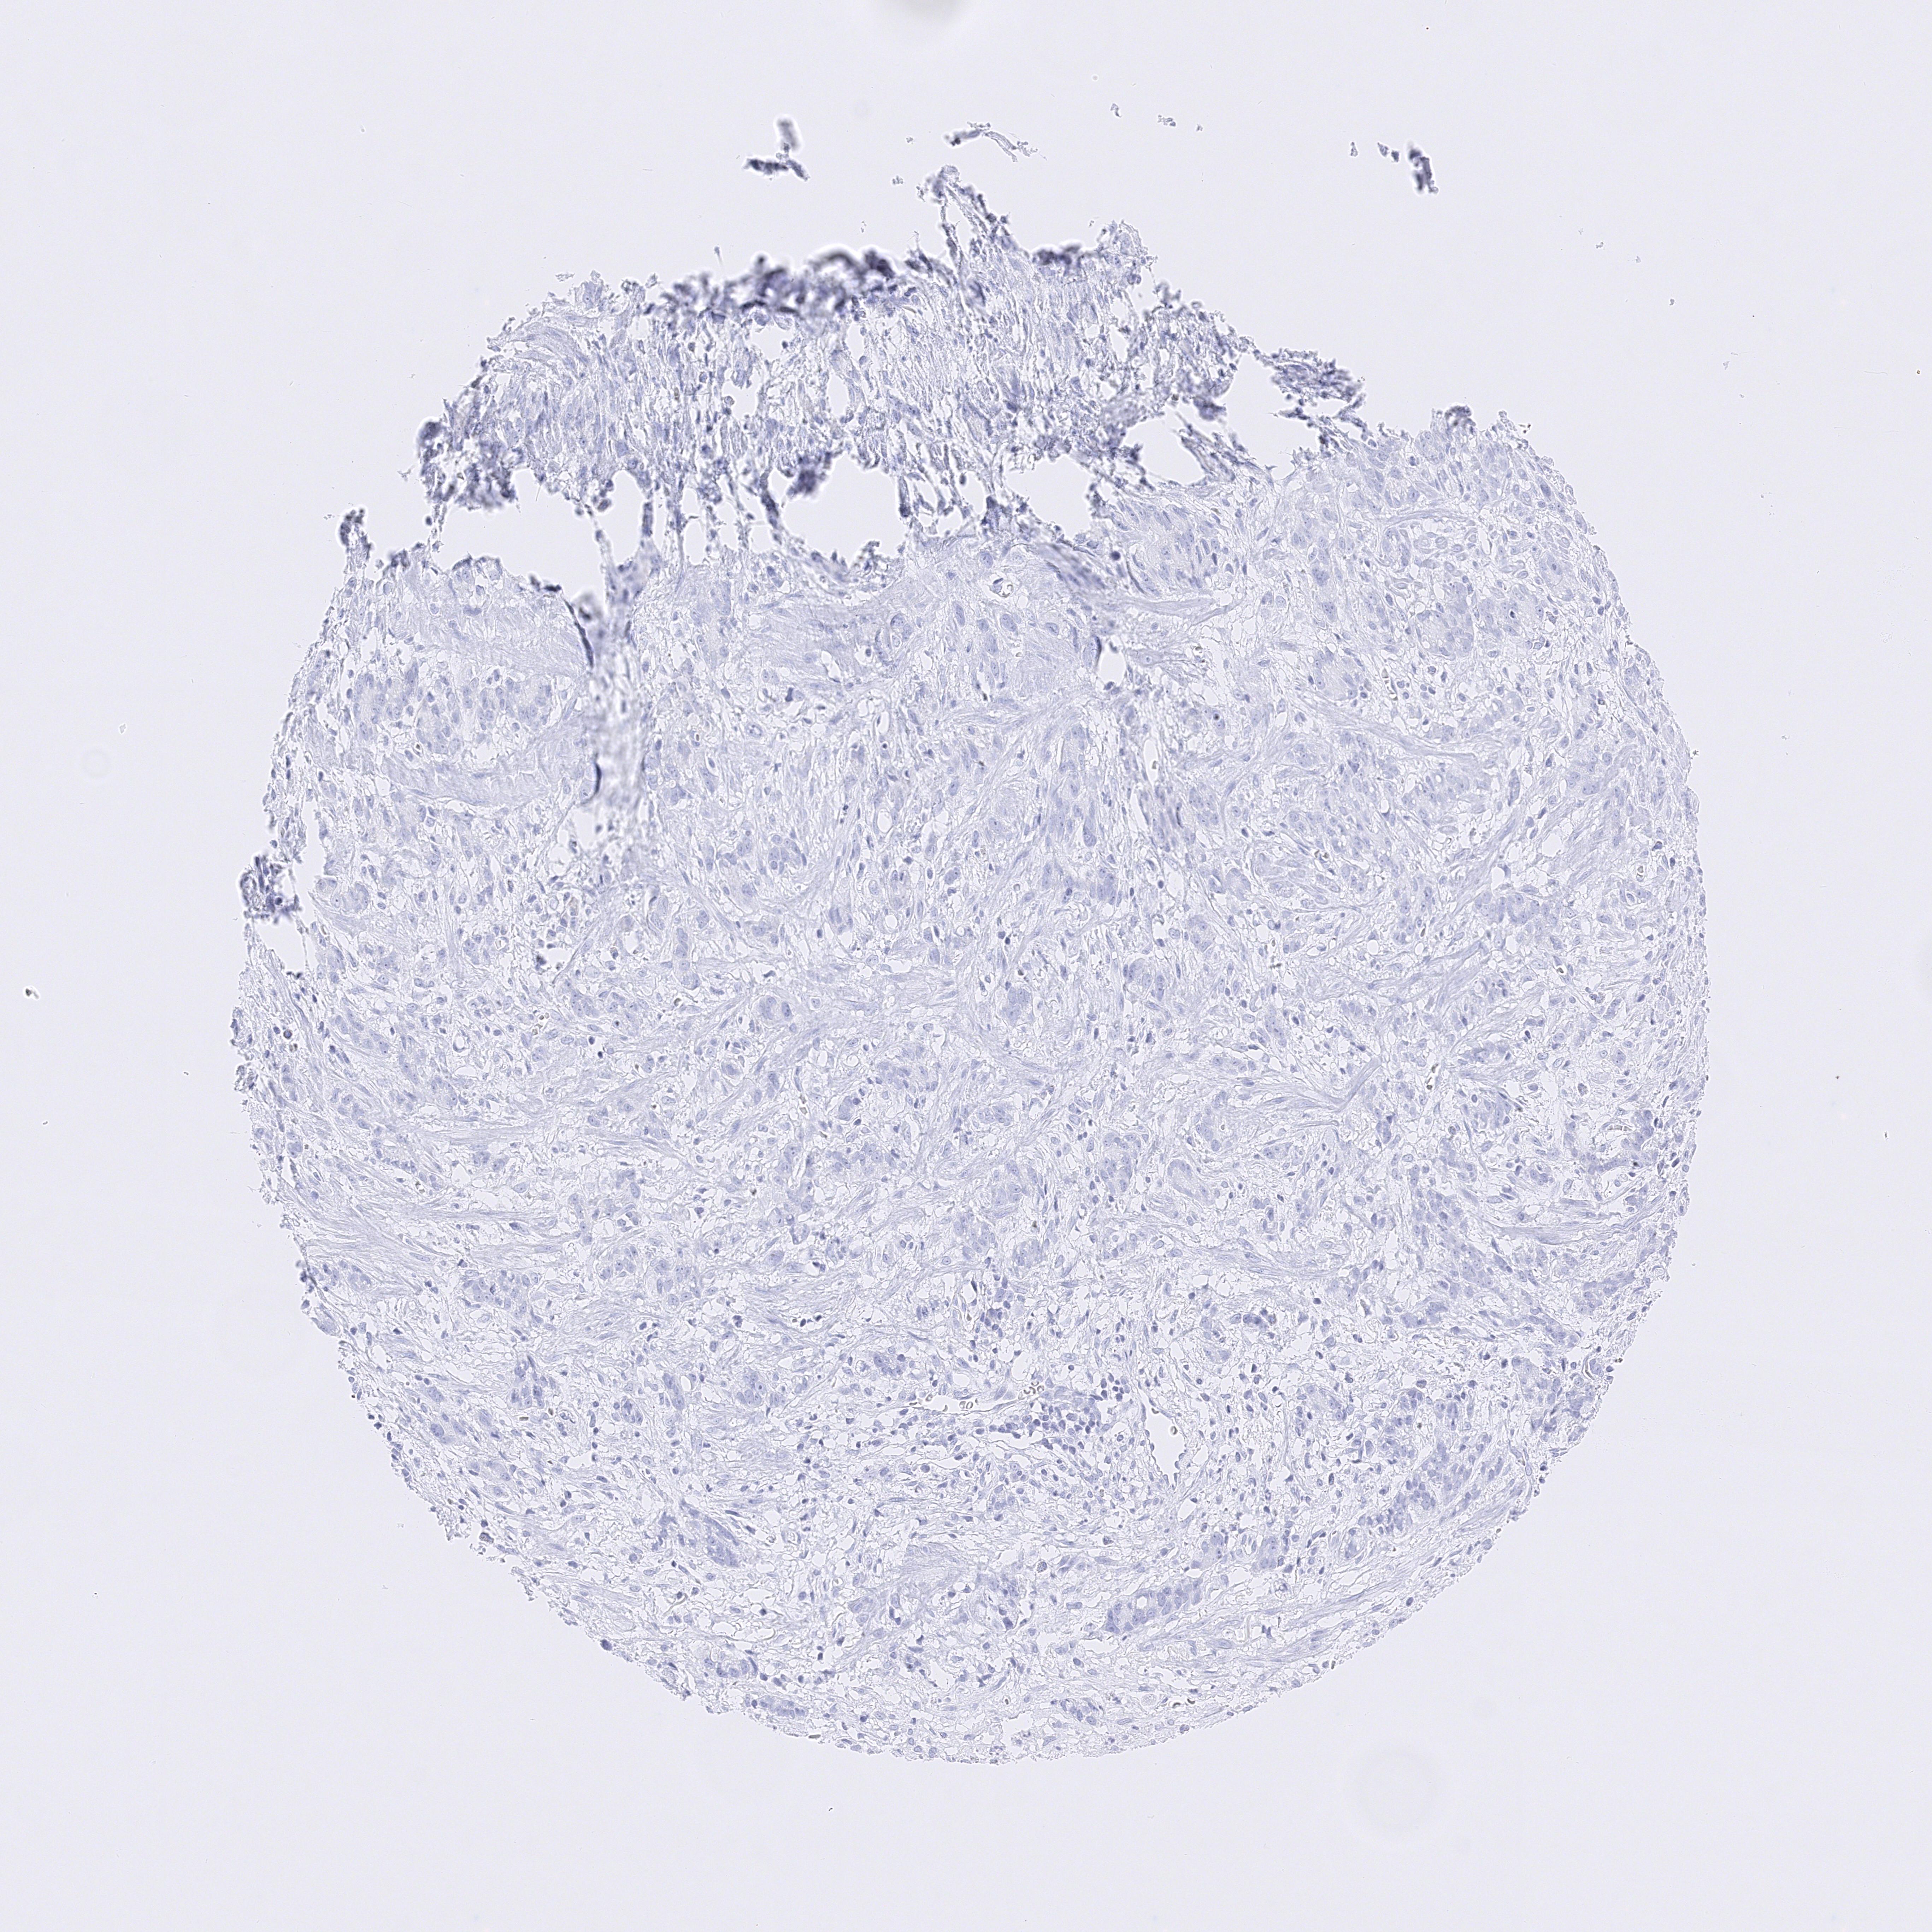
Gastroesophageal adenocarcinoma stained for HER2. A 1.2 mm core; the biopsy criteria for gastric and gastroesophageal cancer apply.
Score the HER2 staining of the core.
HER2 score: 0, negative. This score means no membrane staining, or staining in fewer than 5 tumor cells.